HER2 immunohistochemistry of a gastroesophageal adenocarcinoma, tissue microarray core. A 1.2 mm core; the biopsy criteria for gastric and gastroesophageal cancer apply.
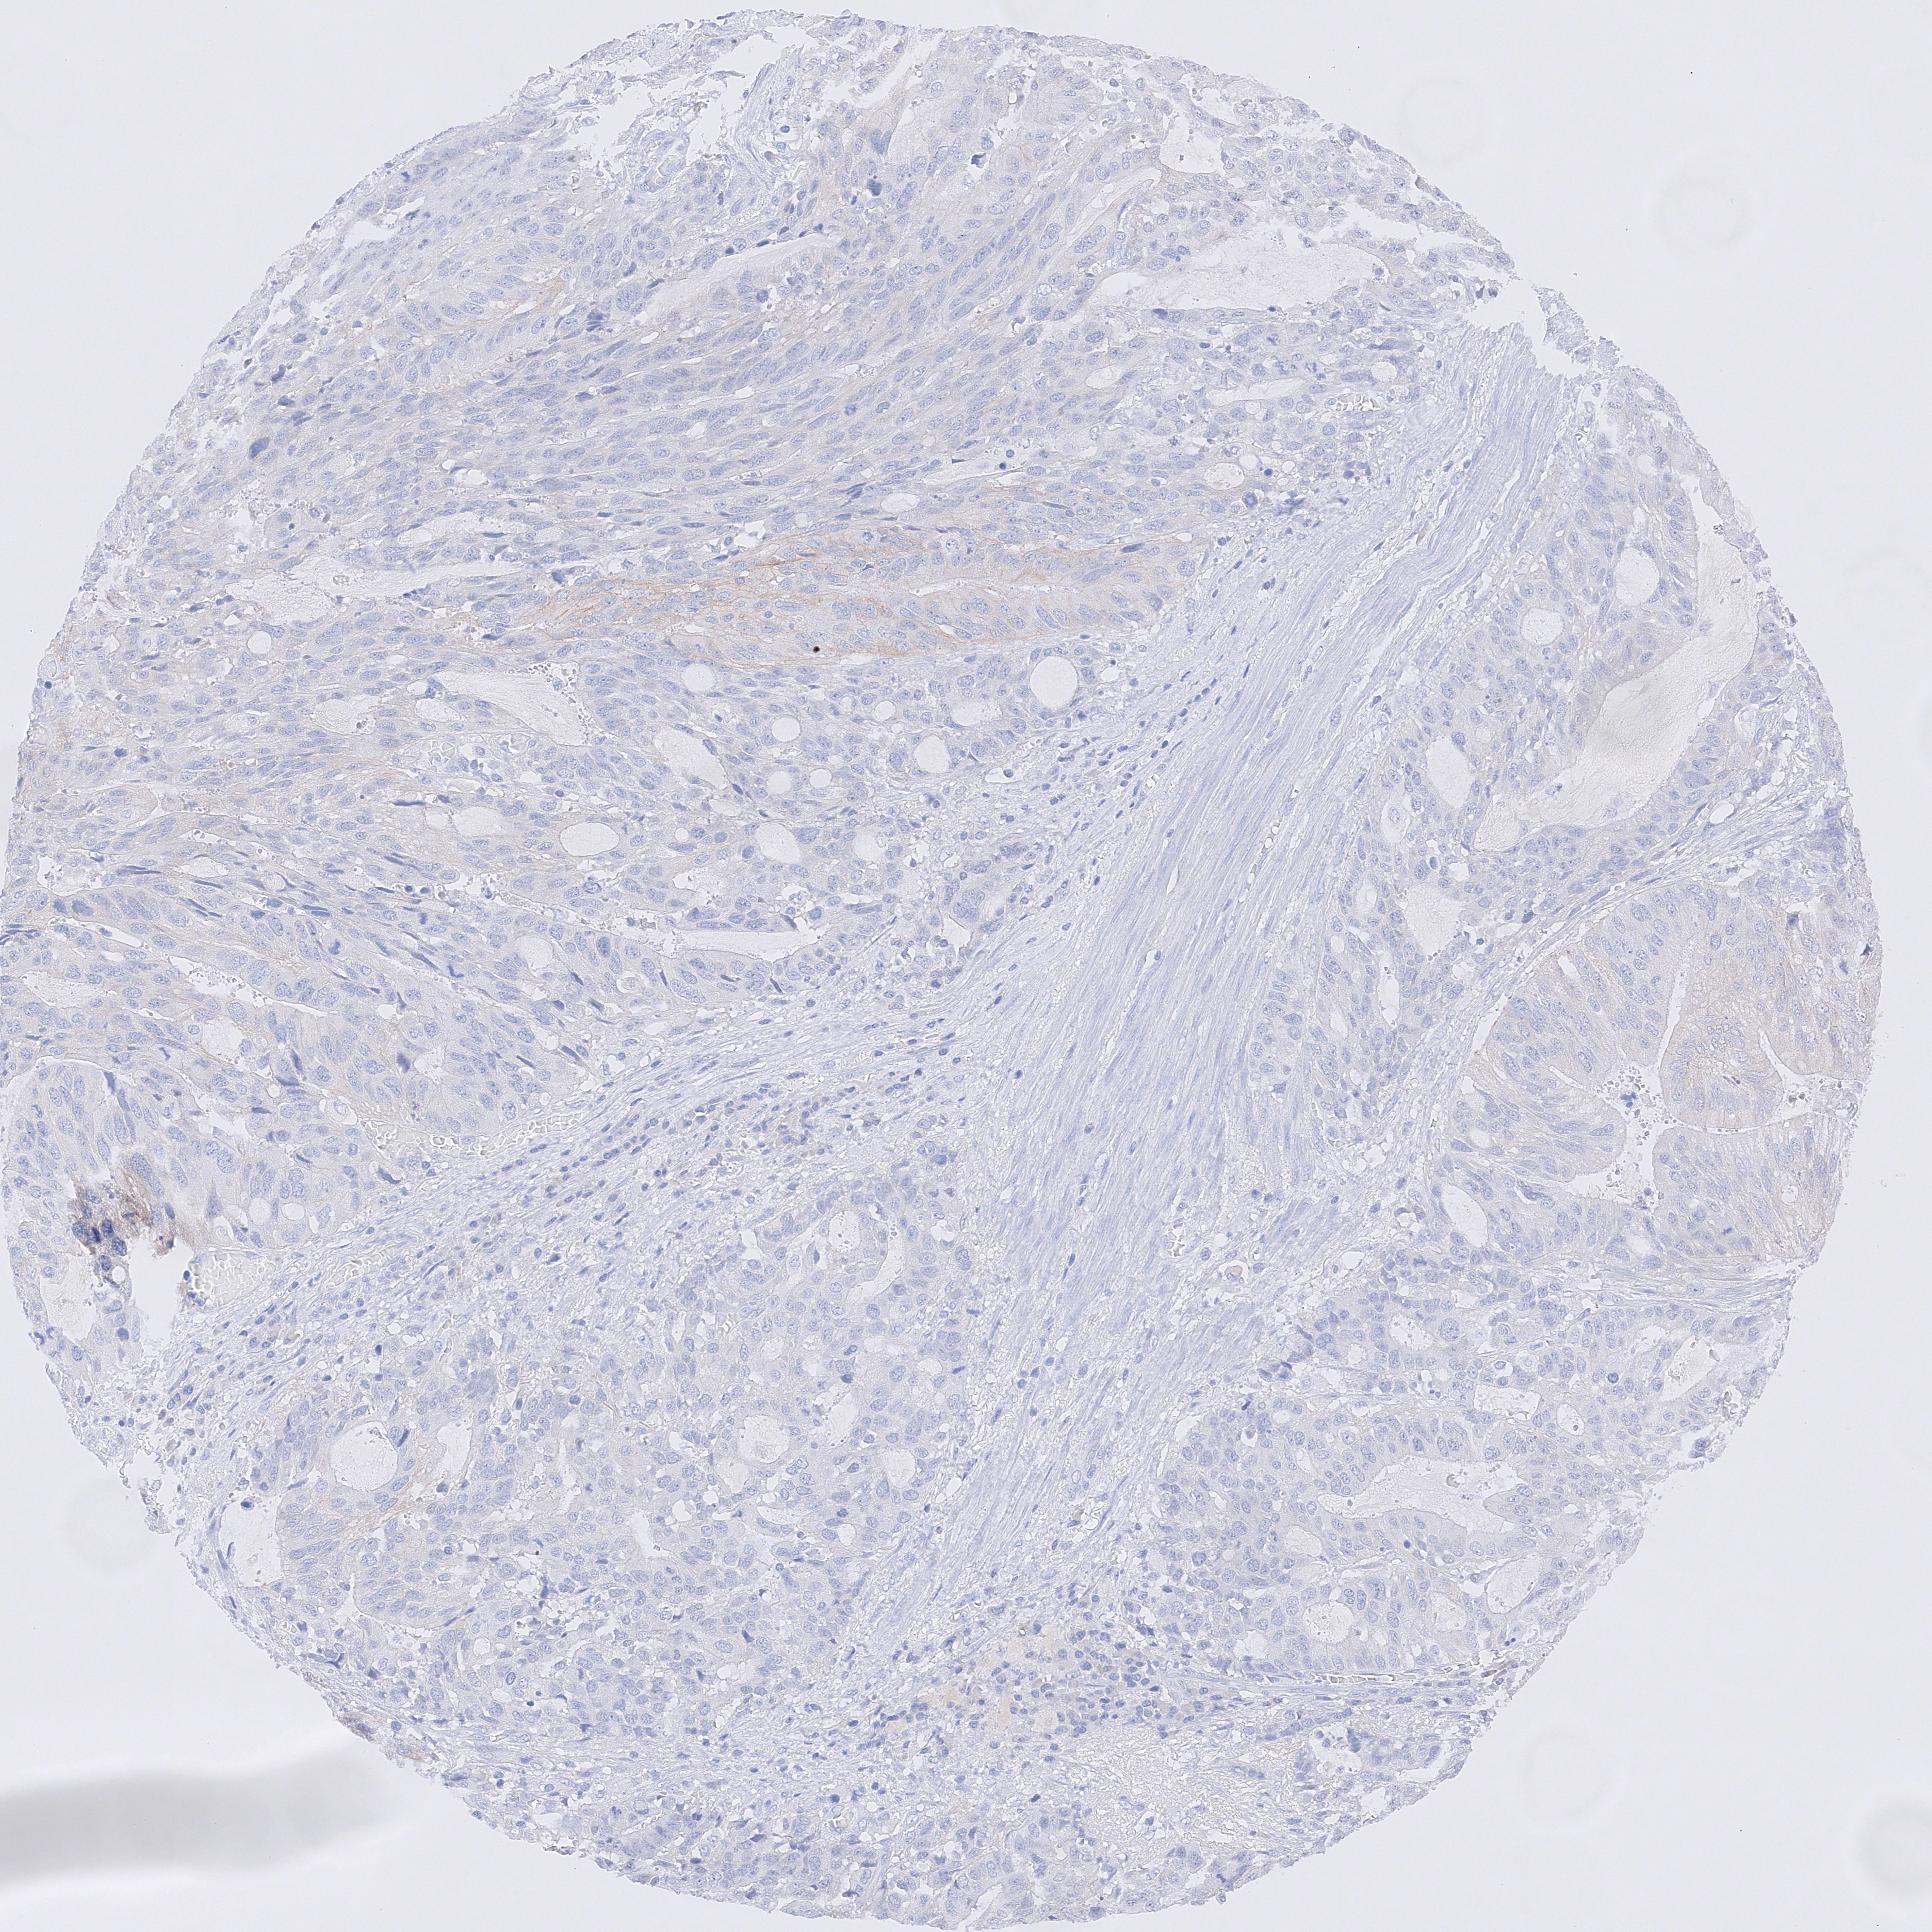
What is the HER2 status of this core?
The core is HER2-negative.